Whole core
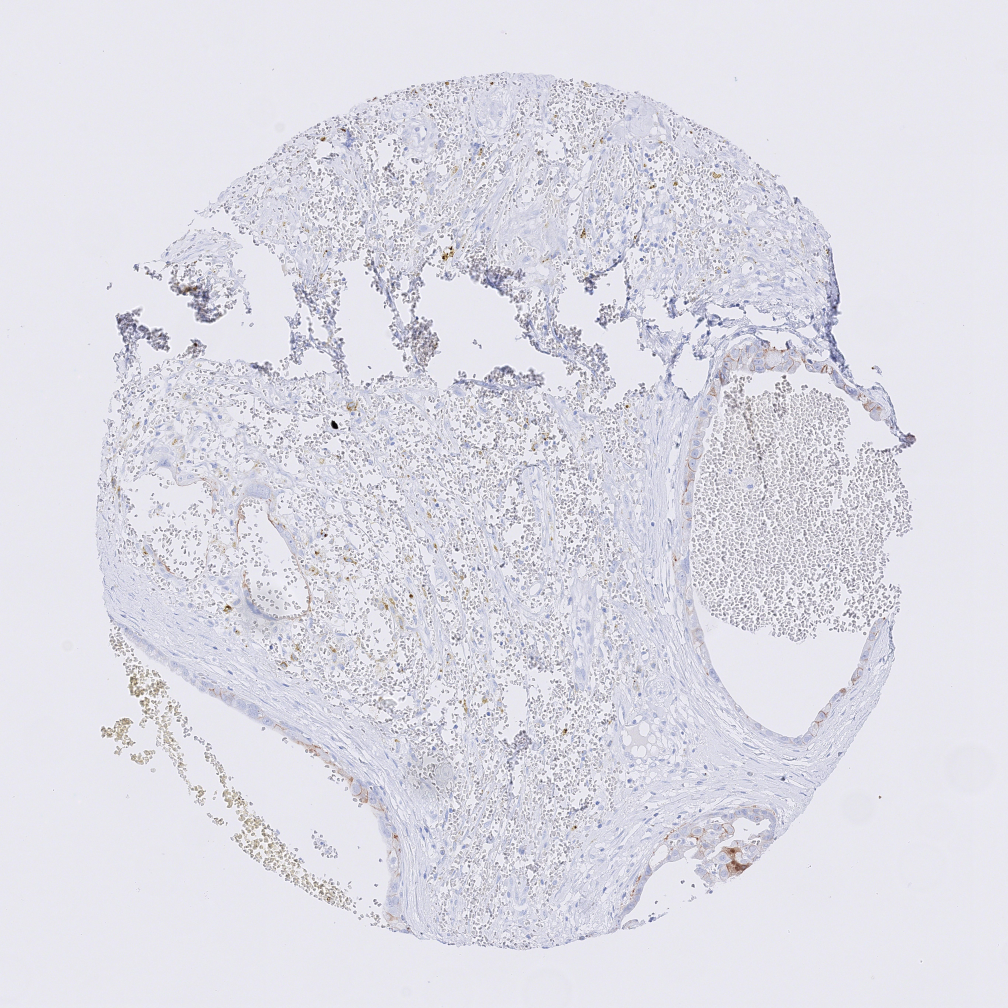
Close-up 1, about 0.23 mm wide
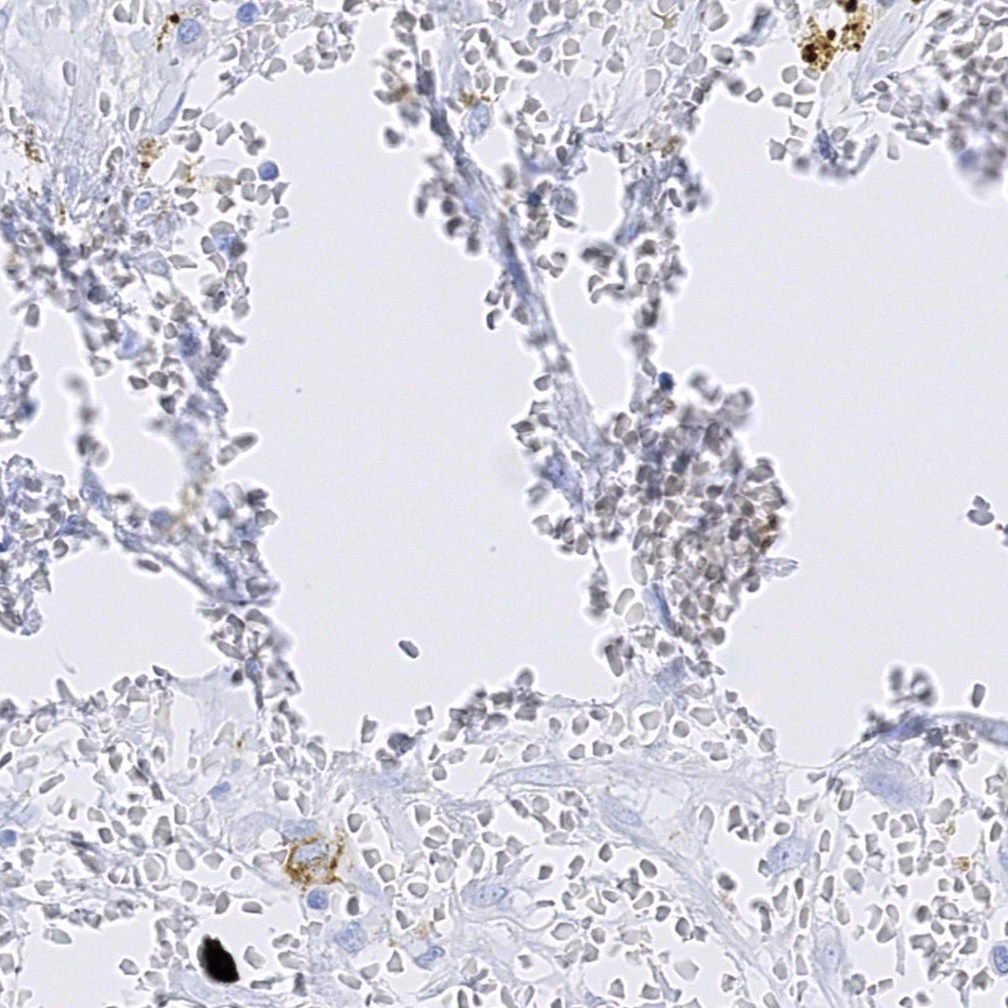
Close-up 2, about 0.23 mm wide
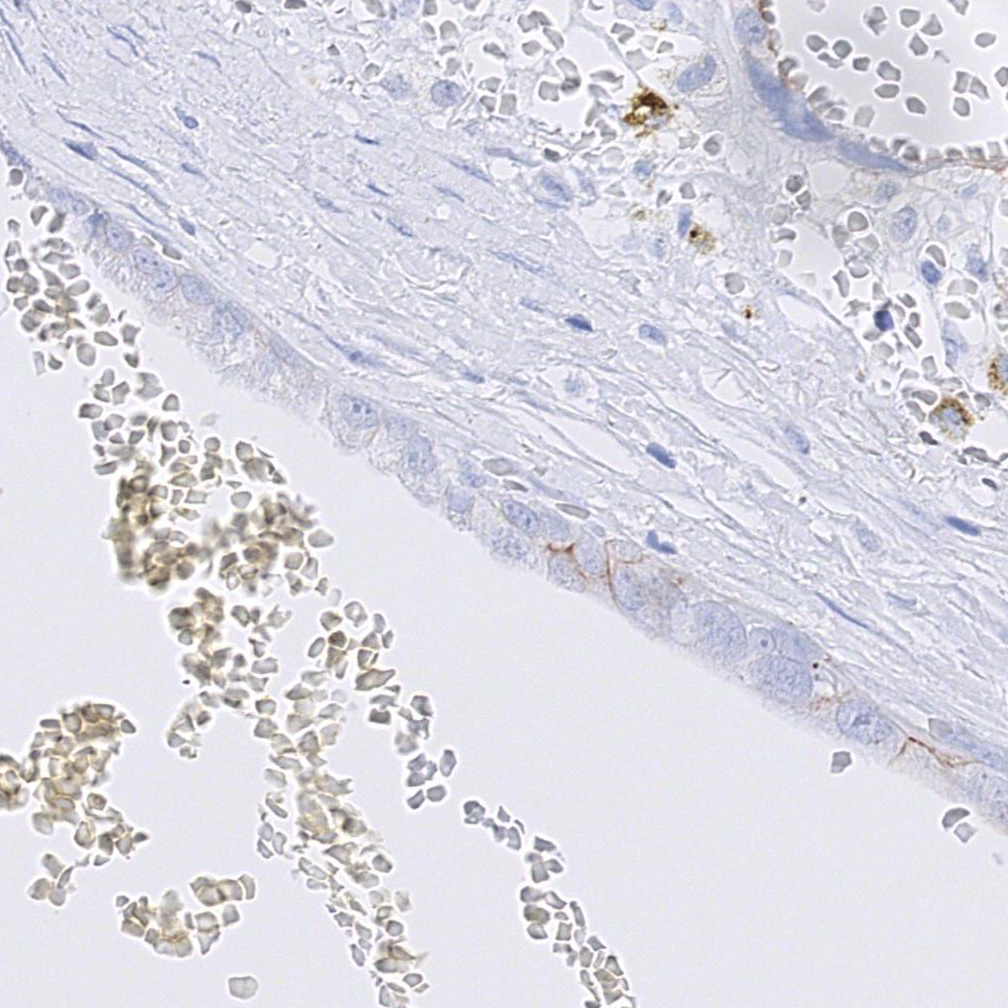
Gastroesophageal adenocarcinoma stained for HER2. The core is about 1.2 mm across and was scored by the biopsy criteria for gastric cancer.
IHC score: 0
Interpretation: negative